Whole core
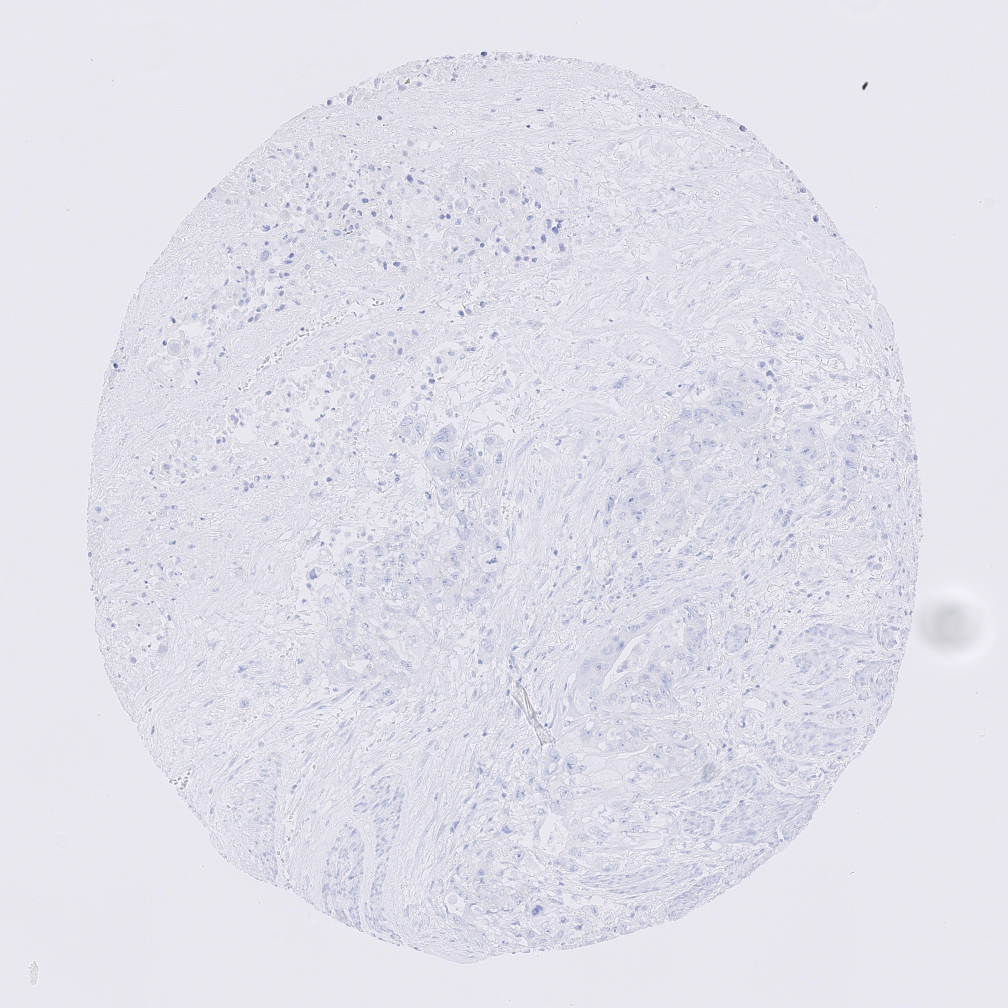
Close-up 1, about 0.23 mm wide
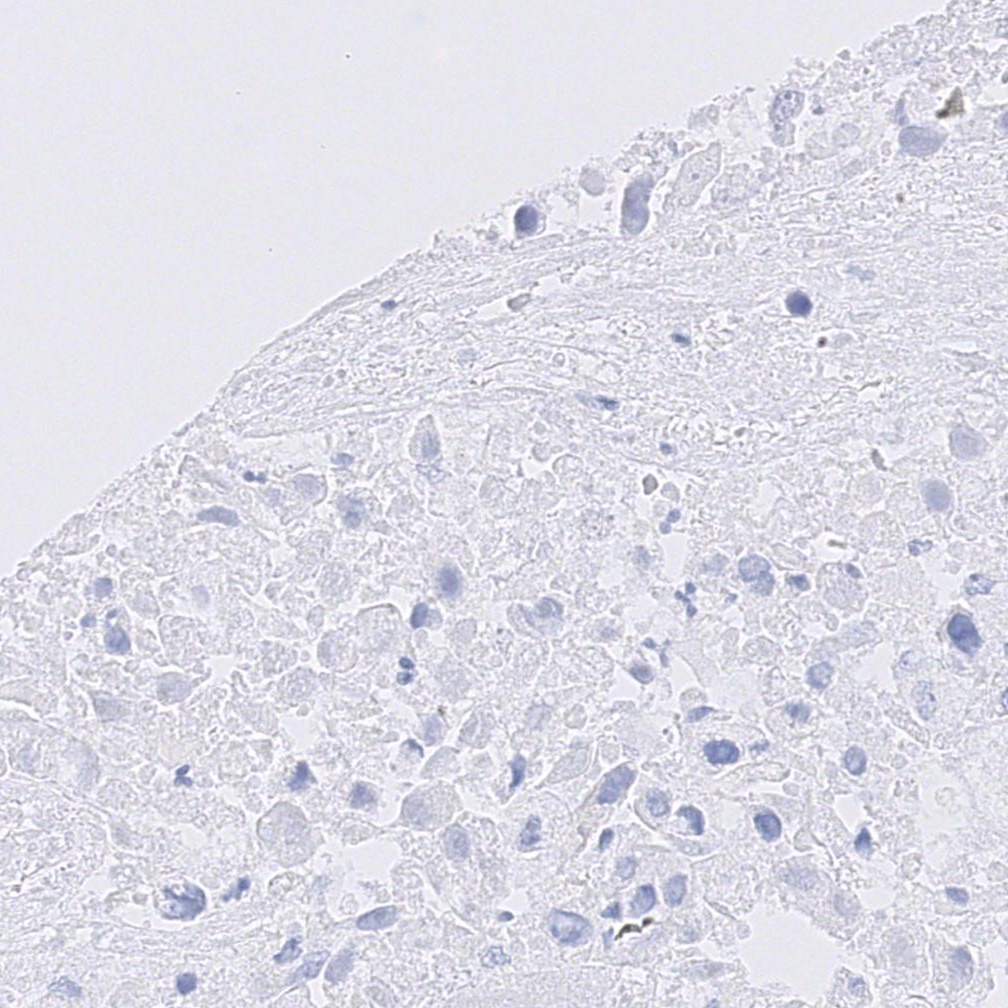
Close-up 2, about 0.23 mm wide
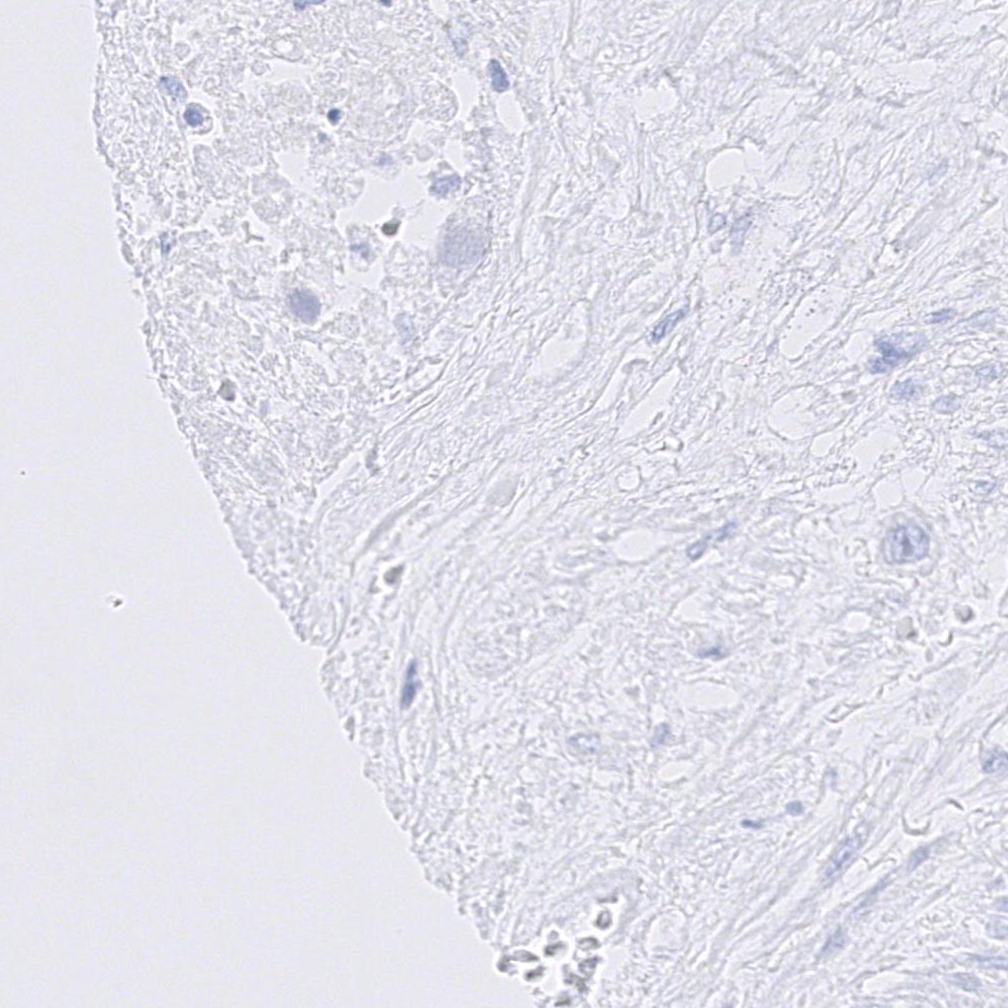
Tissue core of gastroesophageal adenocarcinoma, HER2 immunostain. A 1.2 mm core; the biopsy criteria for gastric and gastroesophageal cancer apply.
{"her2_score": "0", "interpretation": "negative"}